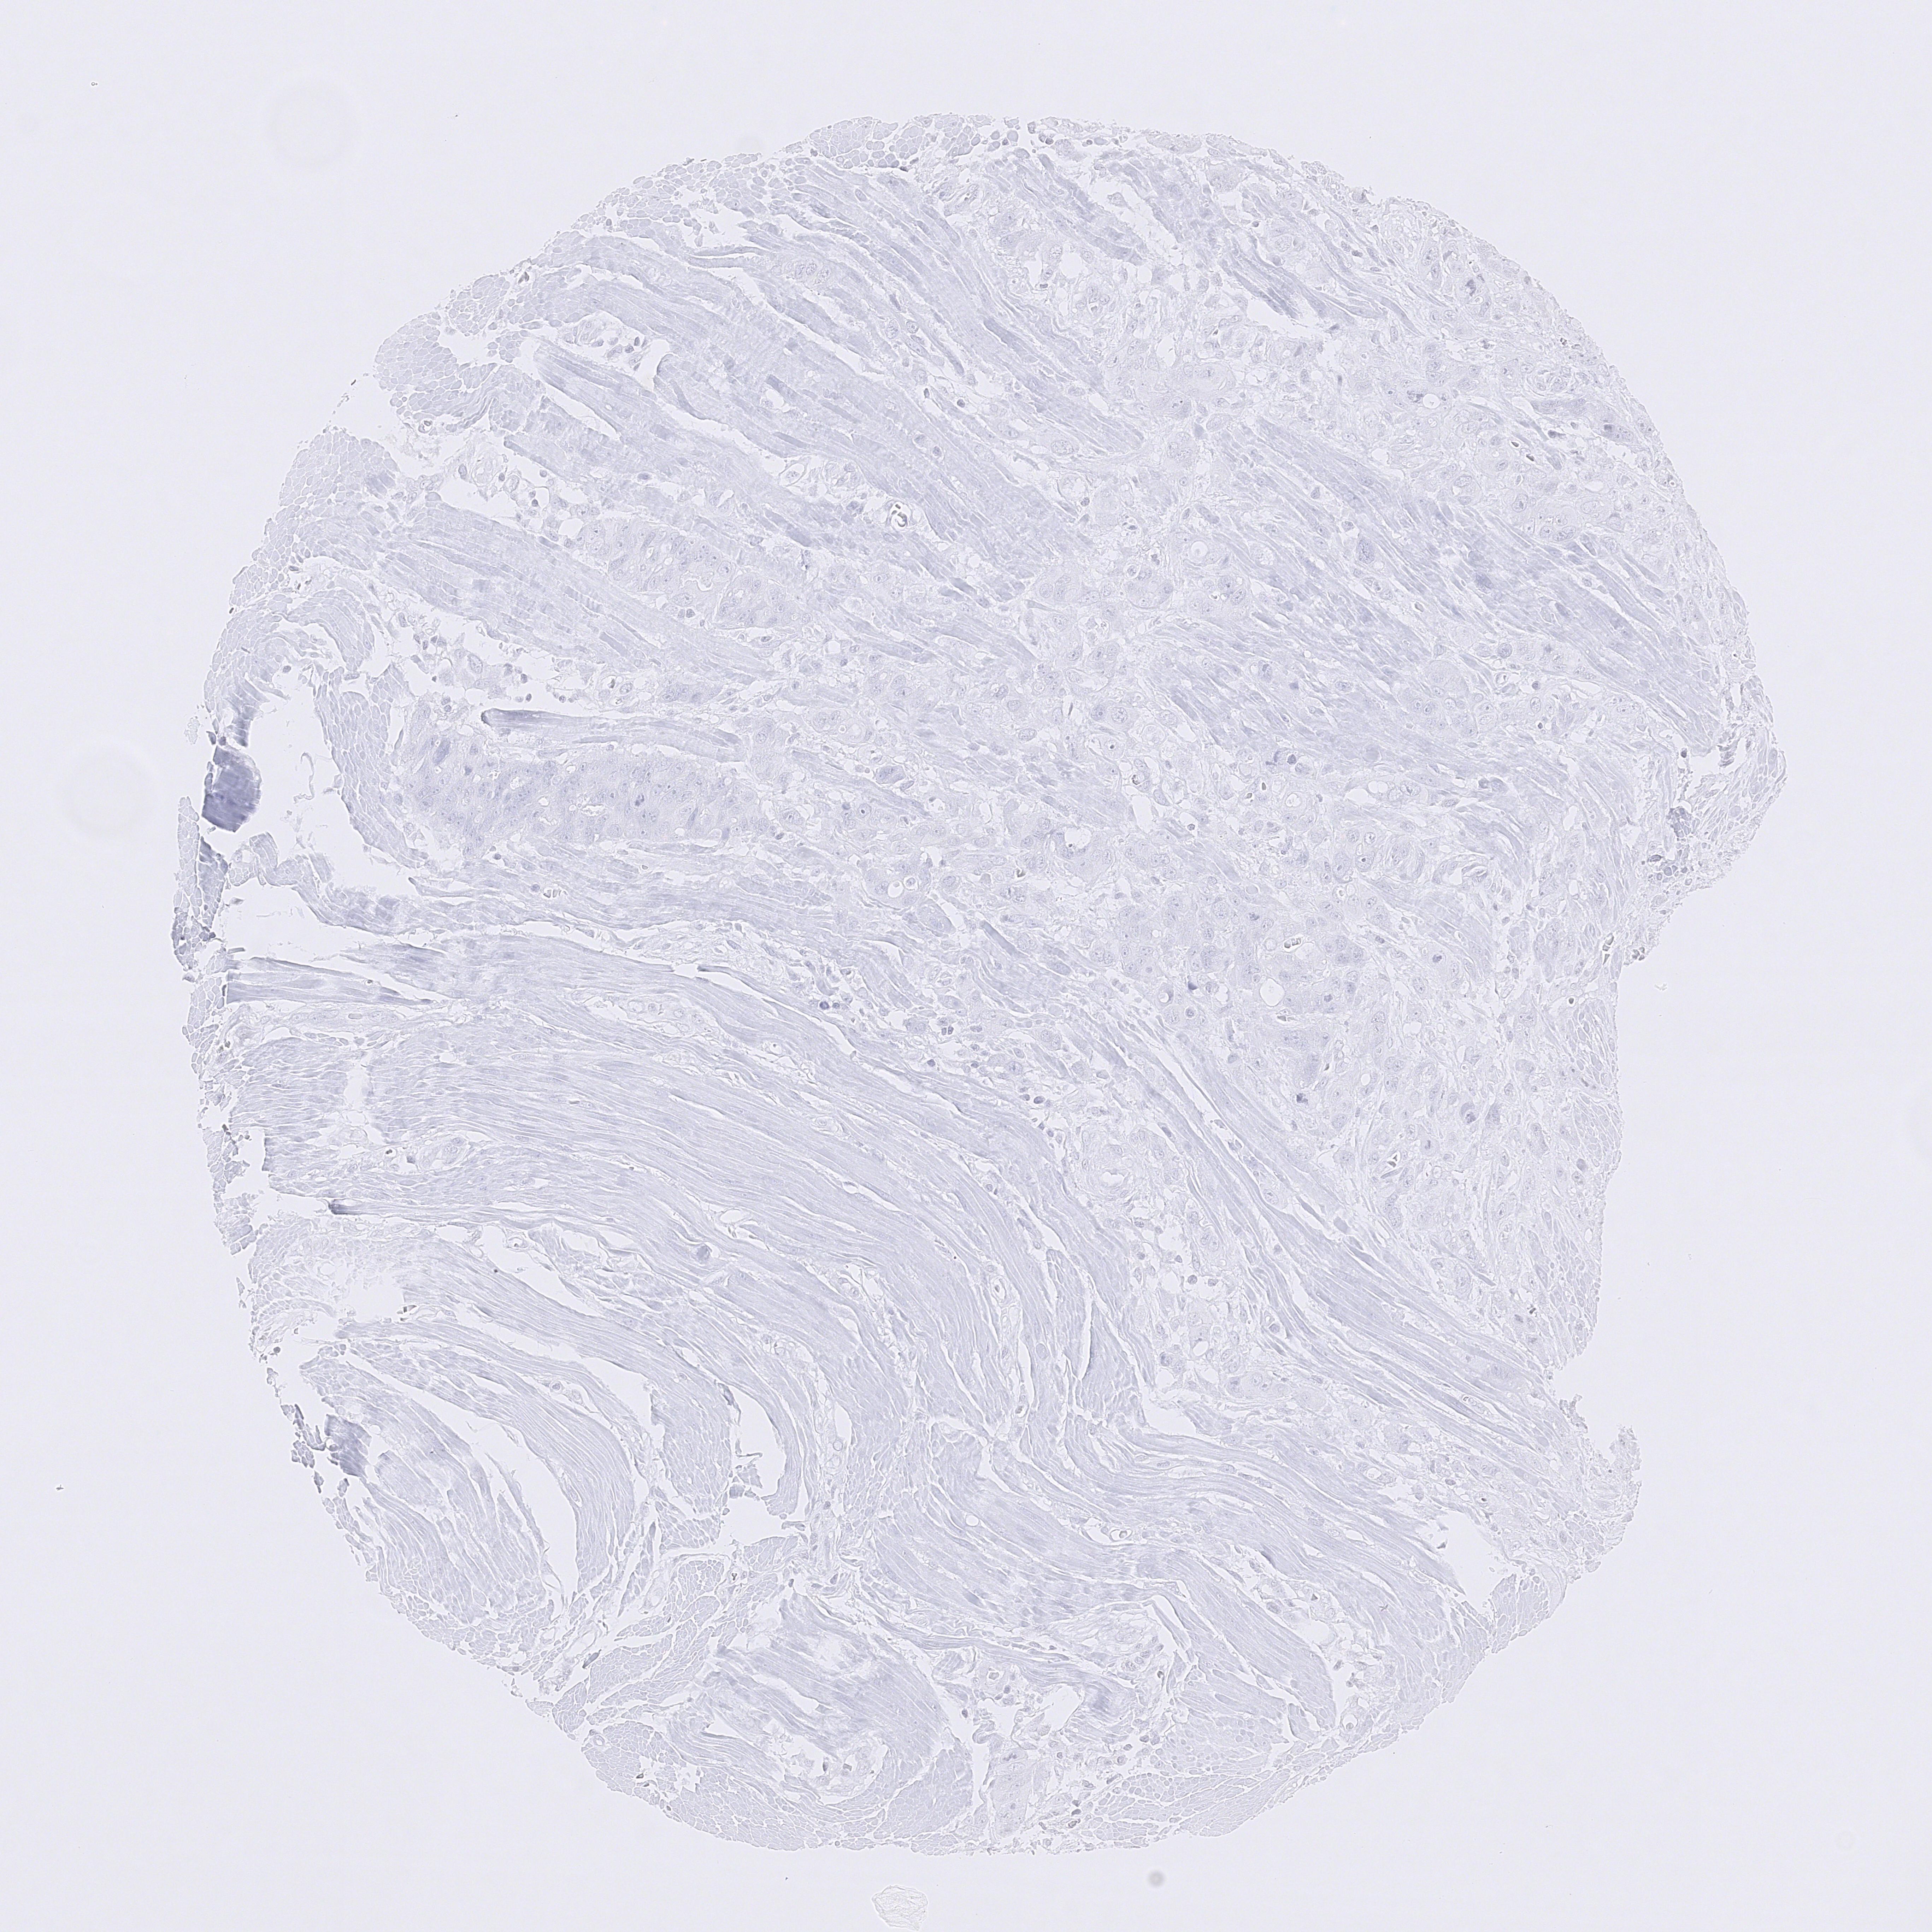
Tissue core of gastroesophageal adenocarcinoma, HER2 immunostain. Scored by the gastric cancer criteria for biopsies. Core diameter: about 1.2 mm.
IHC score: 0
Interpretation: negative